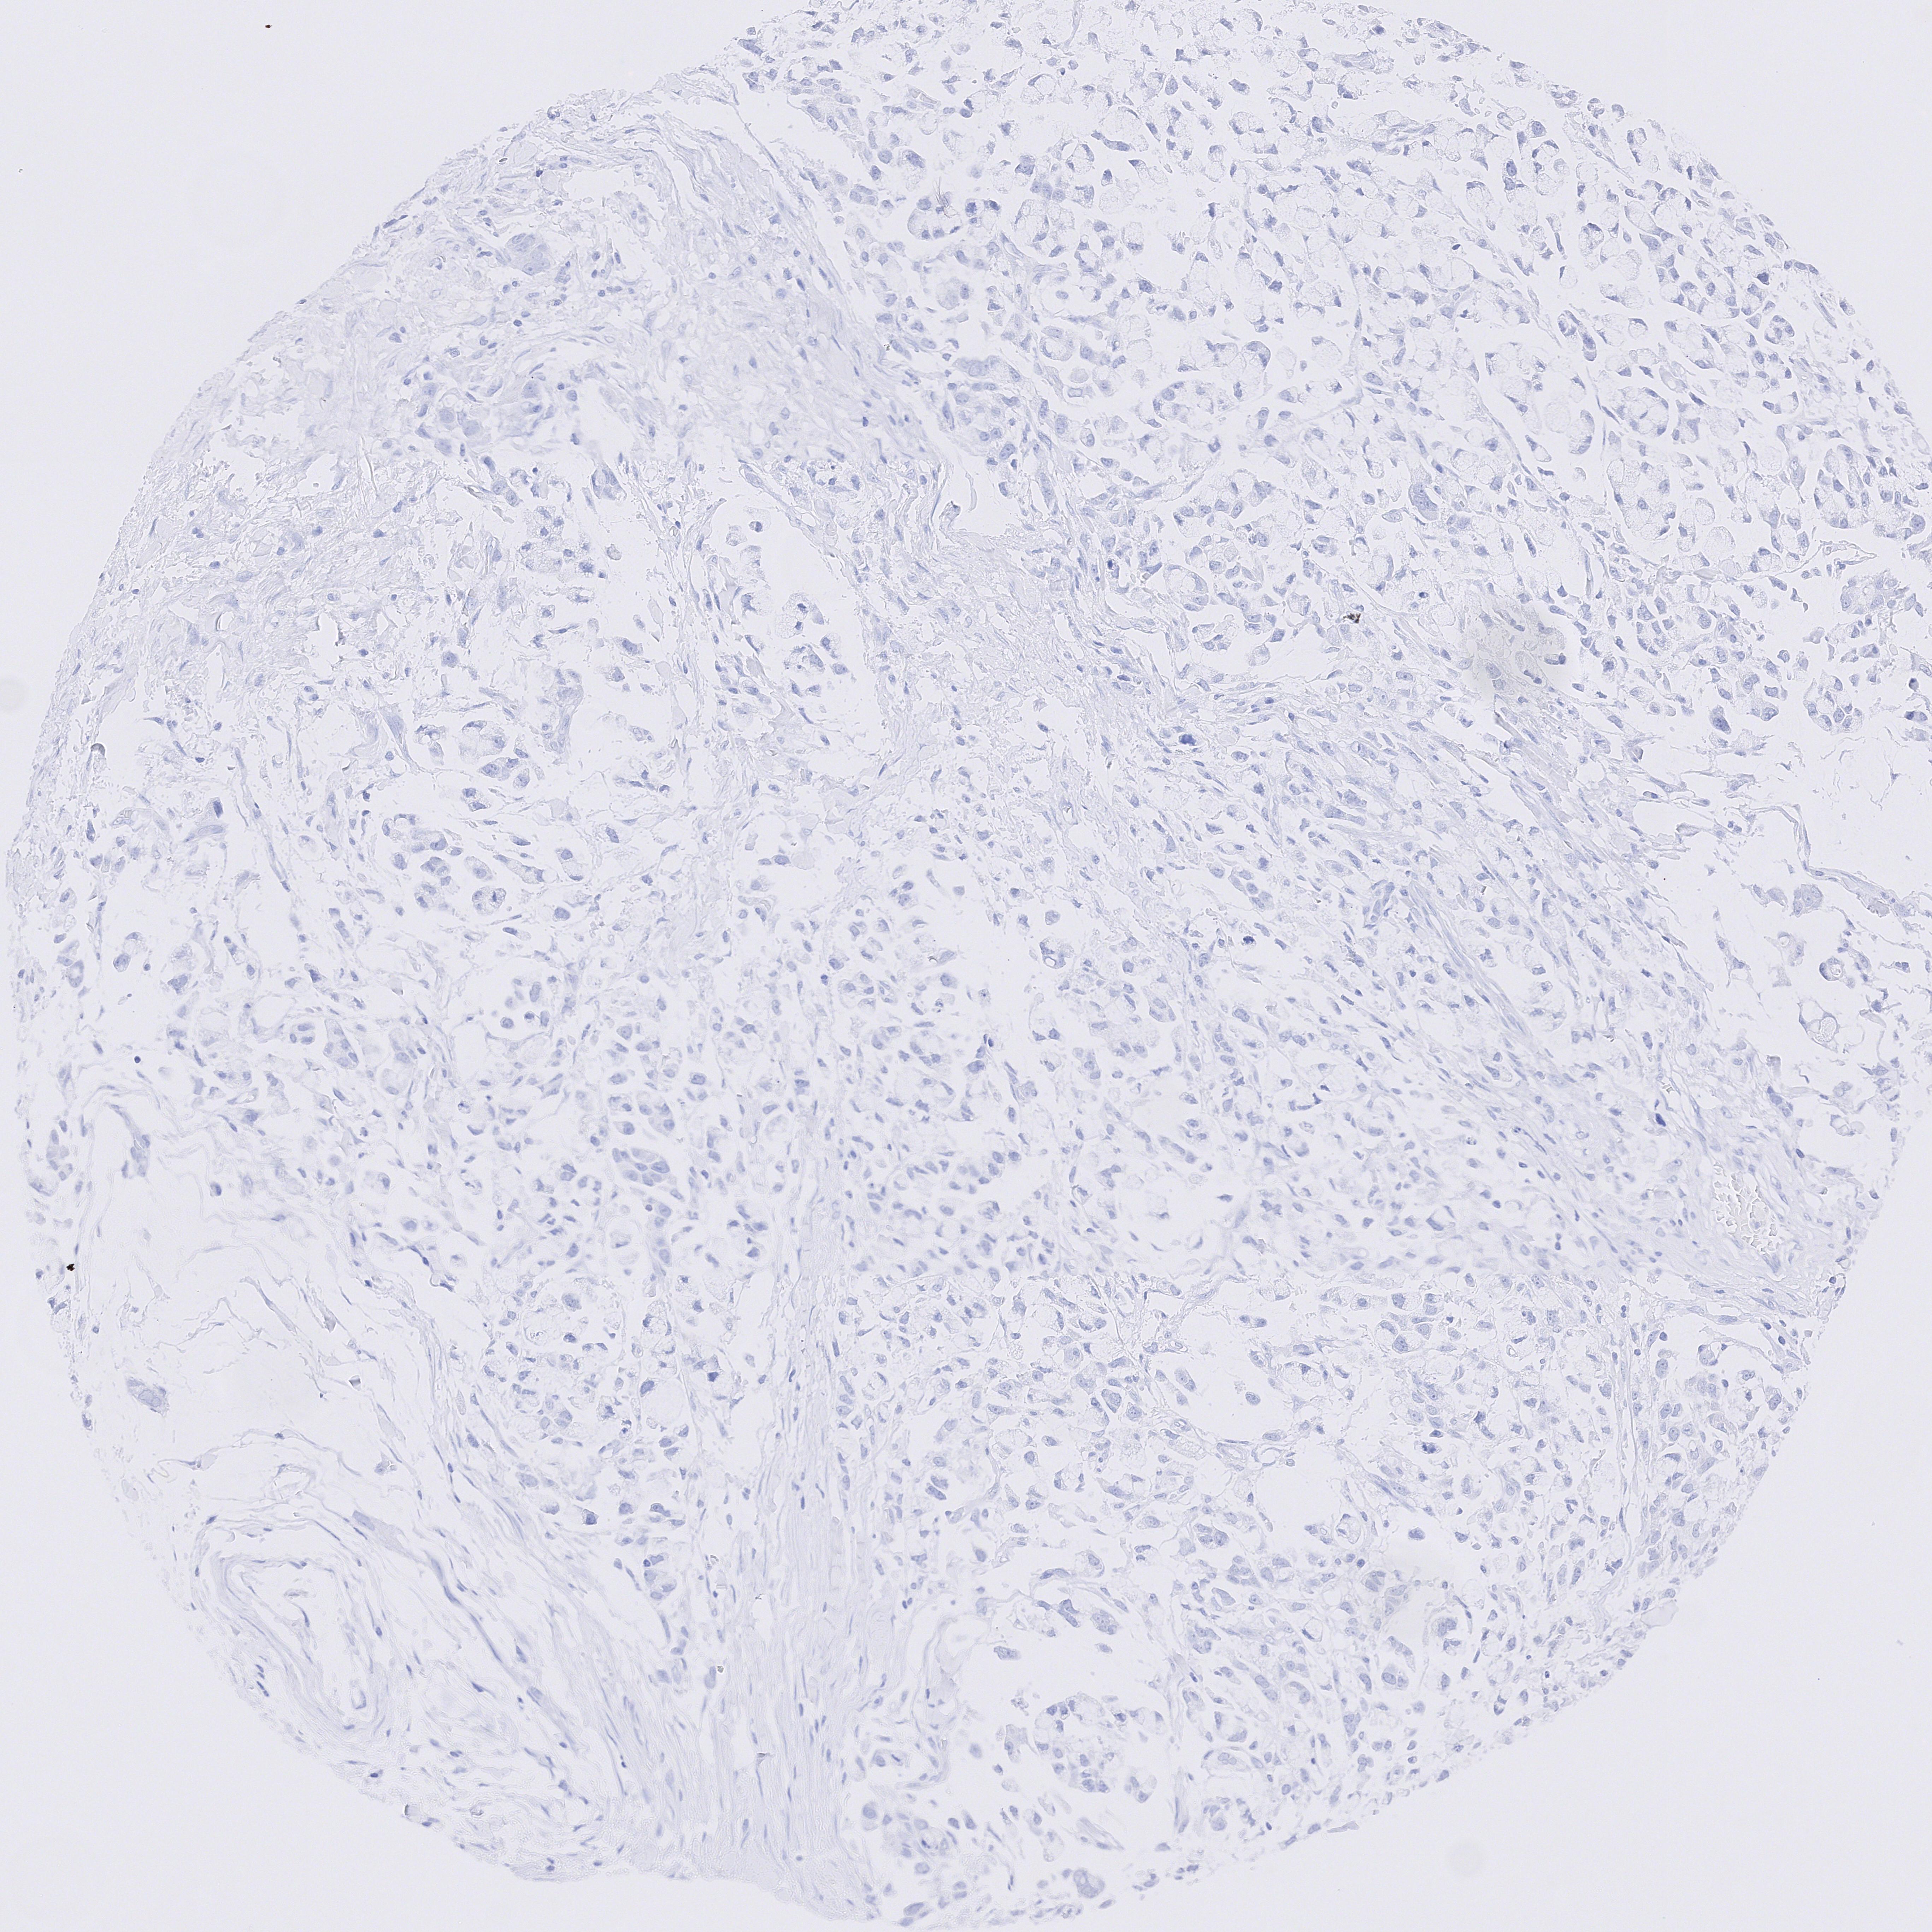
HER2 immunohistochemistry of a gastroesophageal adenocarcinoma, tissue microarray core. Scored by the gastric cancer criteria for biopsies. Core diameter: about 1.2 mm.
IHC score: 0
Interpretation: negative